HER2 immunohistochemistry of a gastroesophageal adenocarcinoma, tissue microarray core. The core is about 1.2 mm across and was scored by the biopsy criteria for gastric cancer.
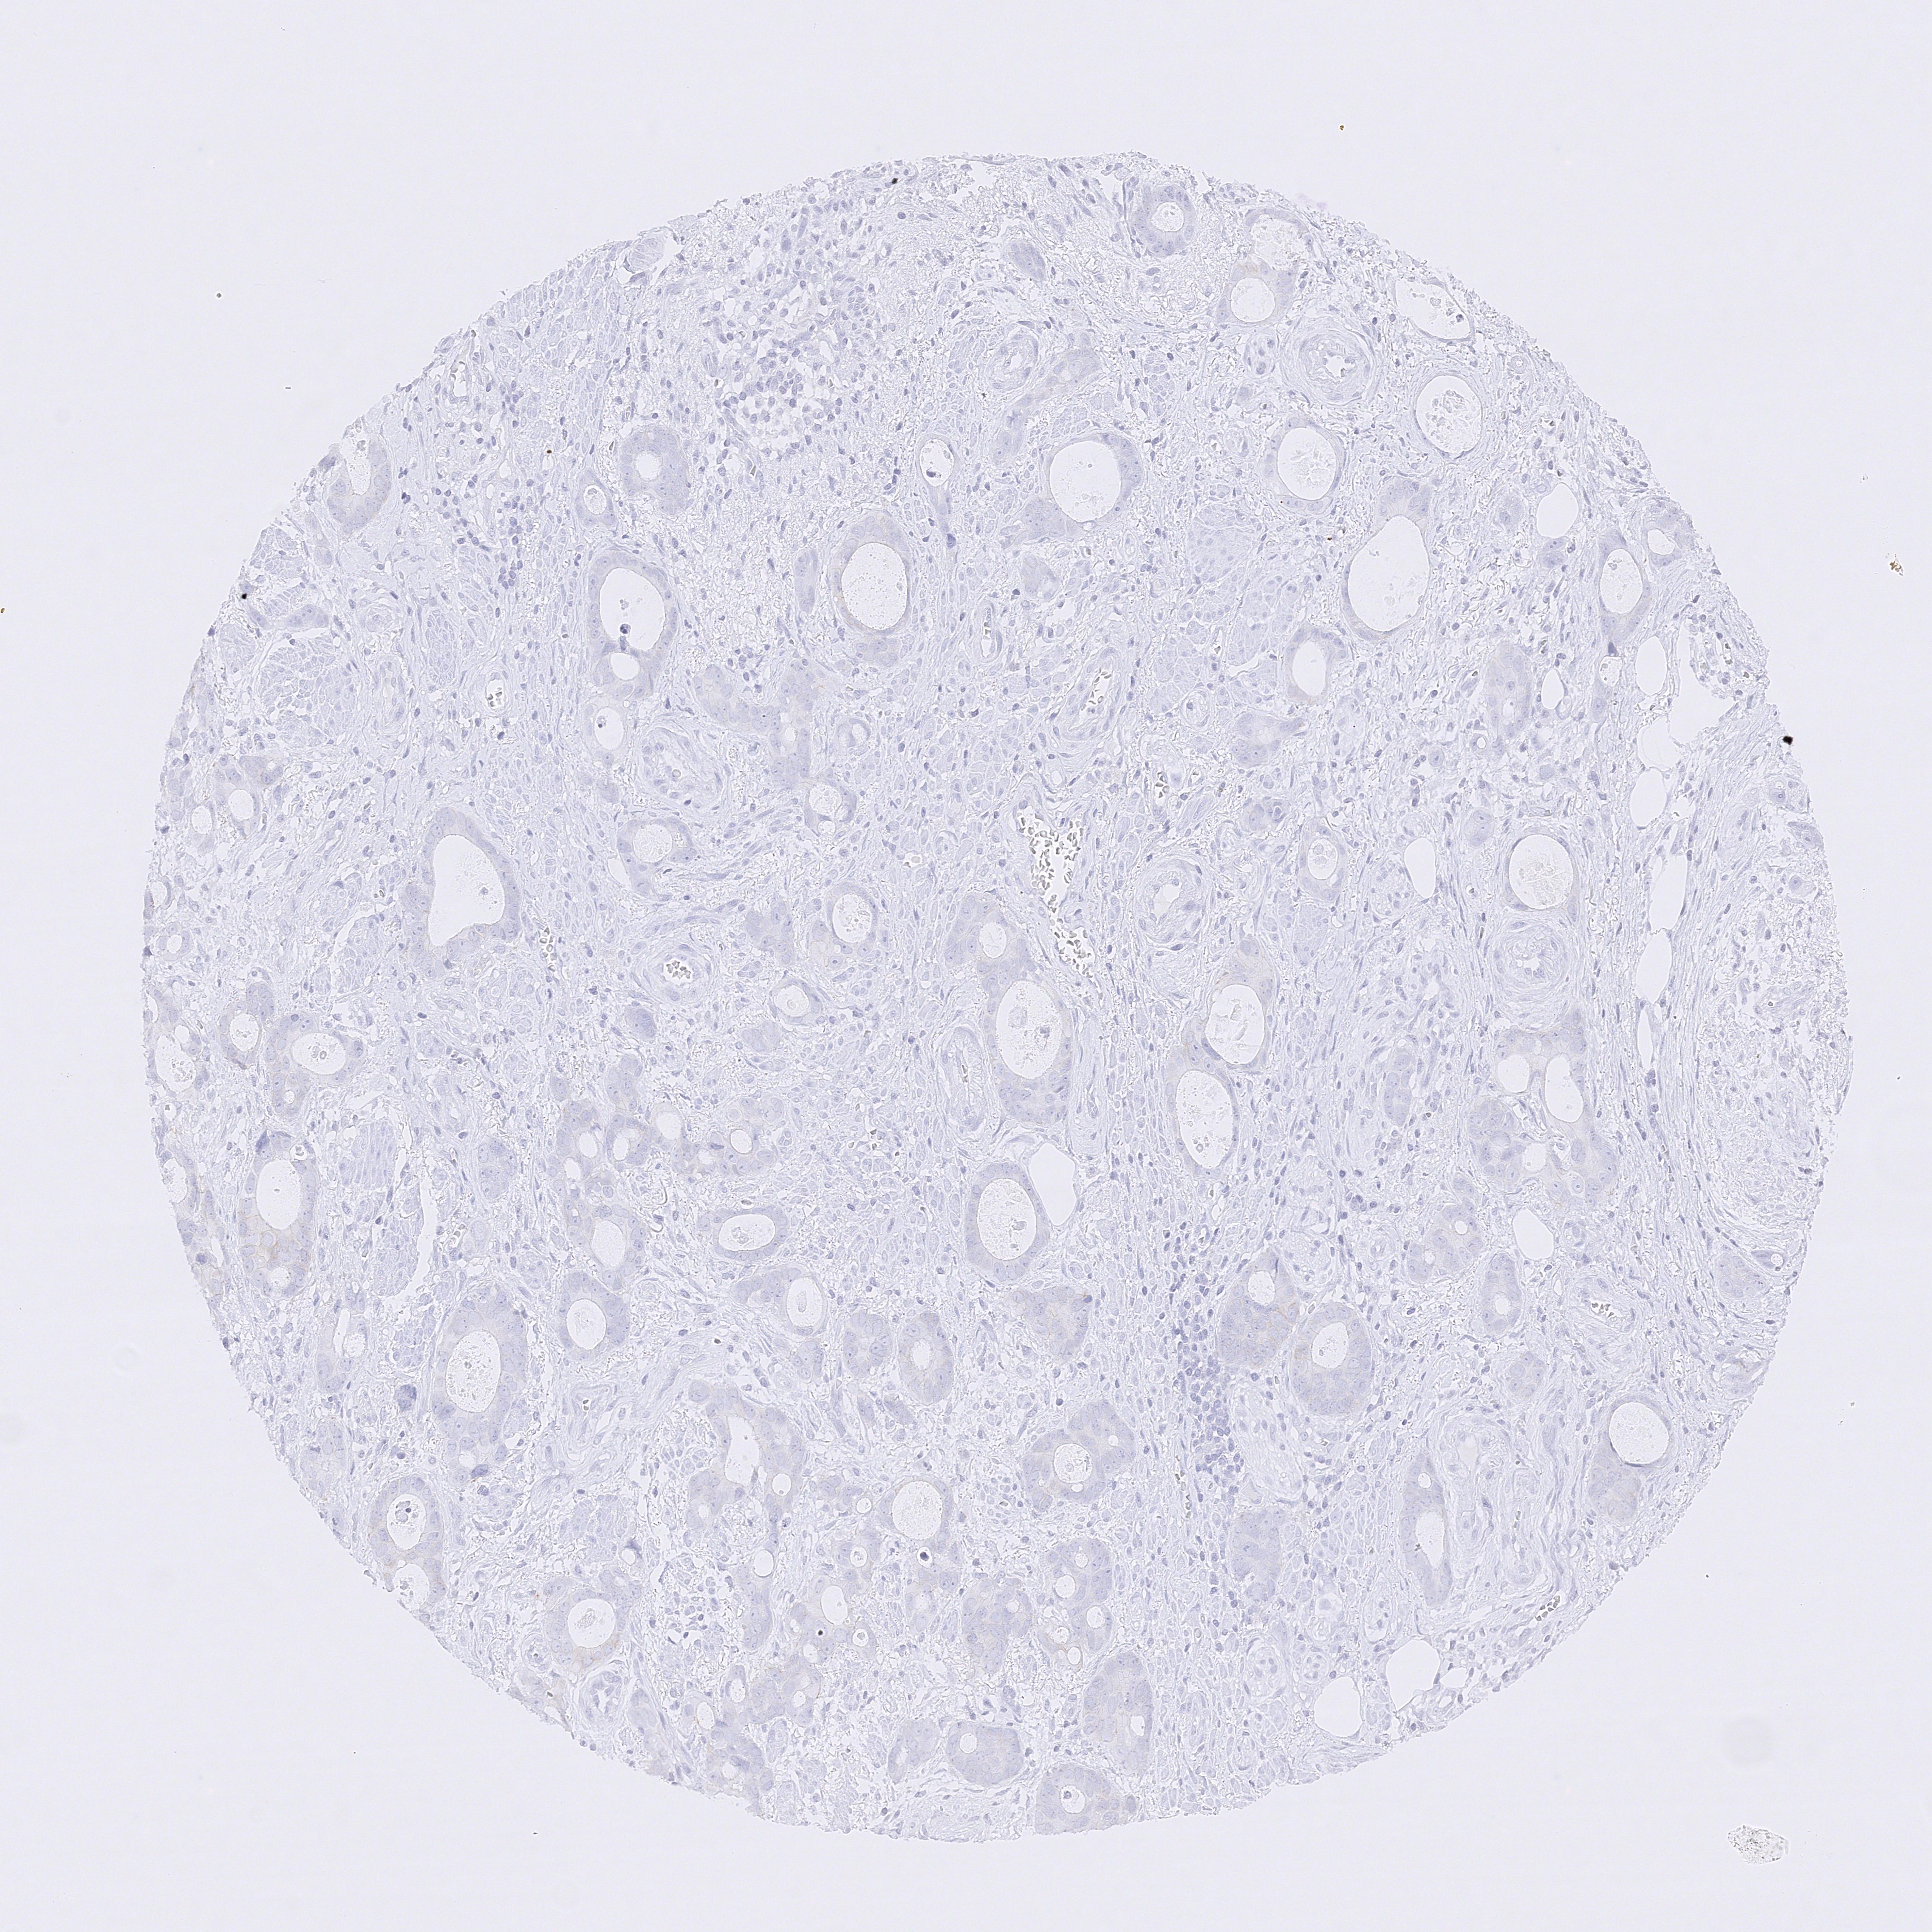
IHC score: 0, negative. This score means no group of 5 or more tumor cells with membrane staining.